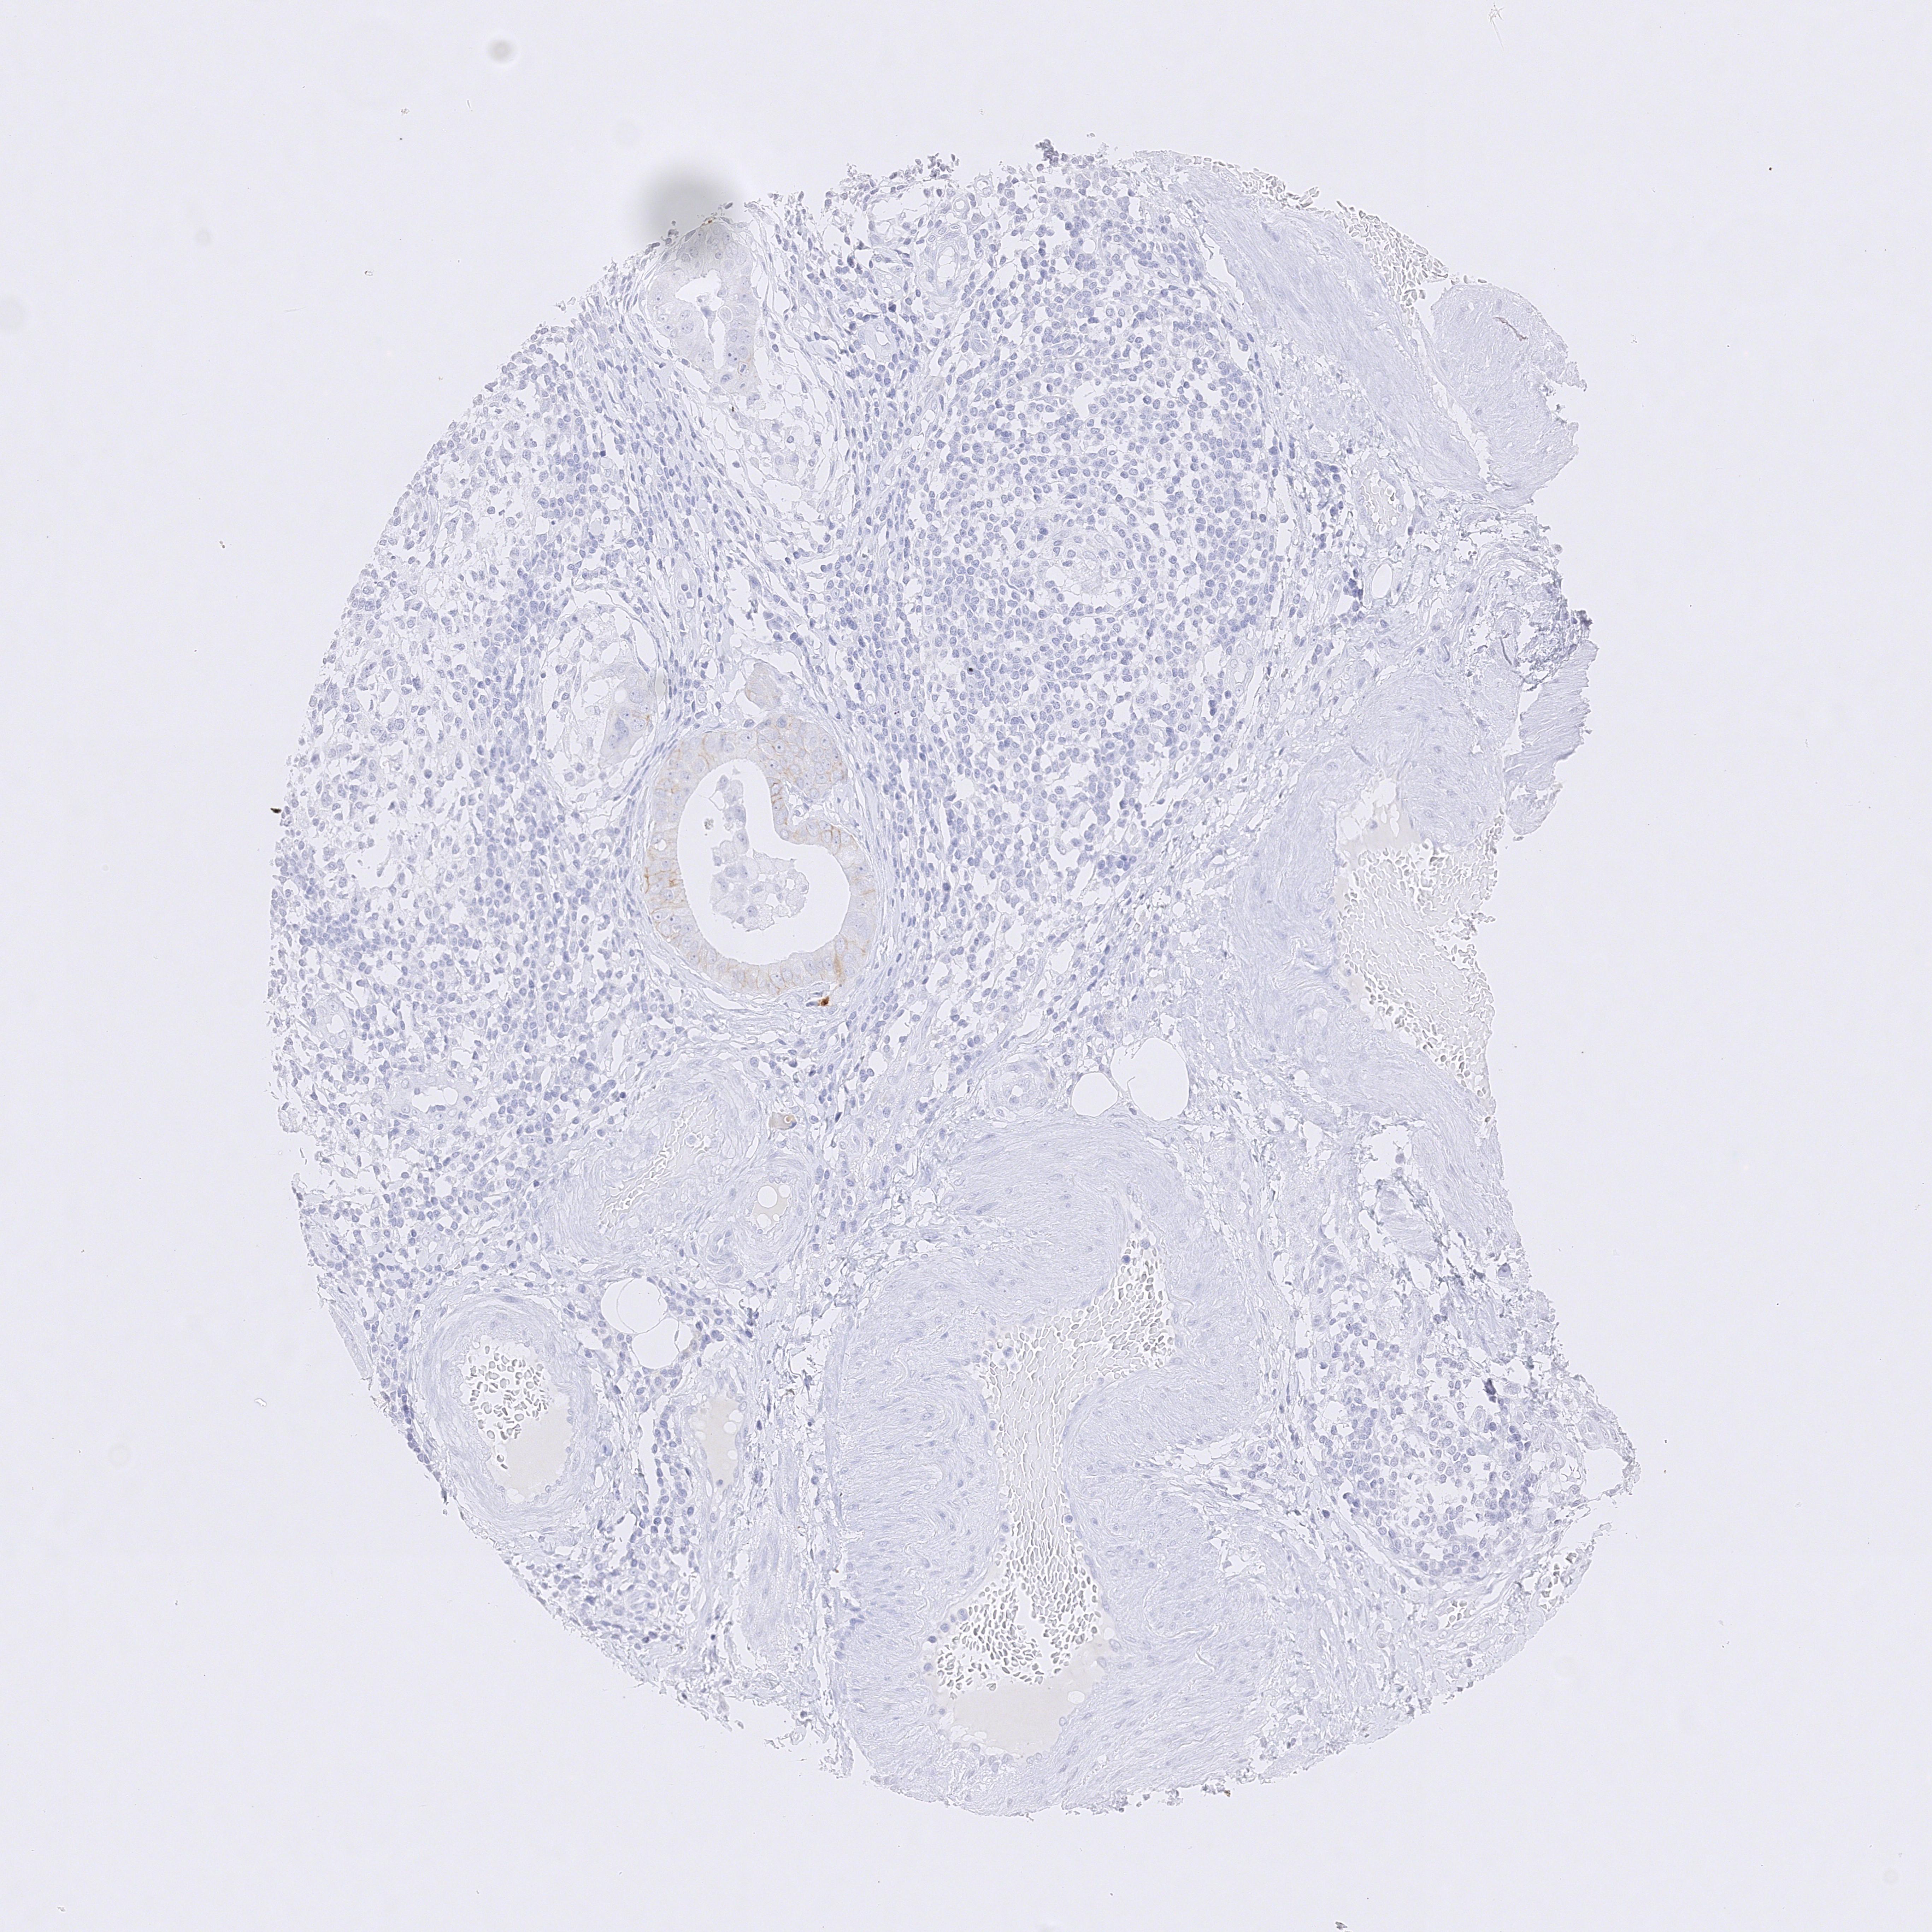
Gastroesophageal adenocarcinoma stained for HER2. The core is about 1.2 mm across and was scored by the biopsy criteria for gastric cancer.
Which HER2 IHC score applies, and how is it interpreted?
IHC score: 0 (negative).